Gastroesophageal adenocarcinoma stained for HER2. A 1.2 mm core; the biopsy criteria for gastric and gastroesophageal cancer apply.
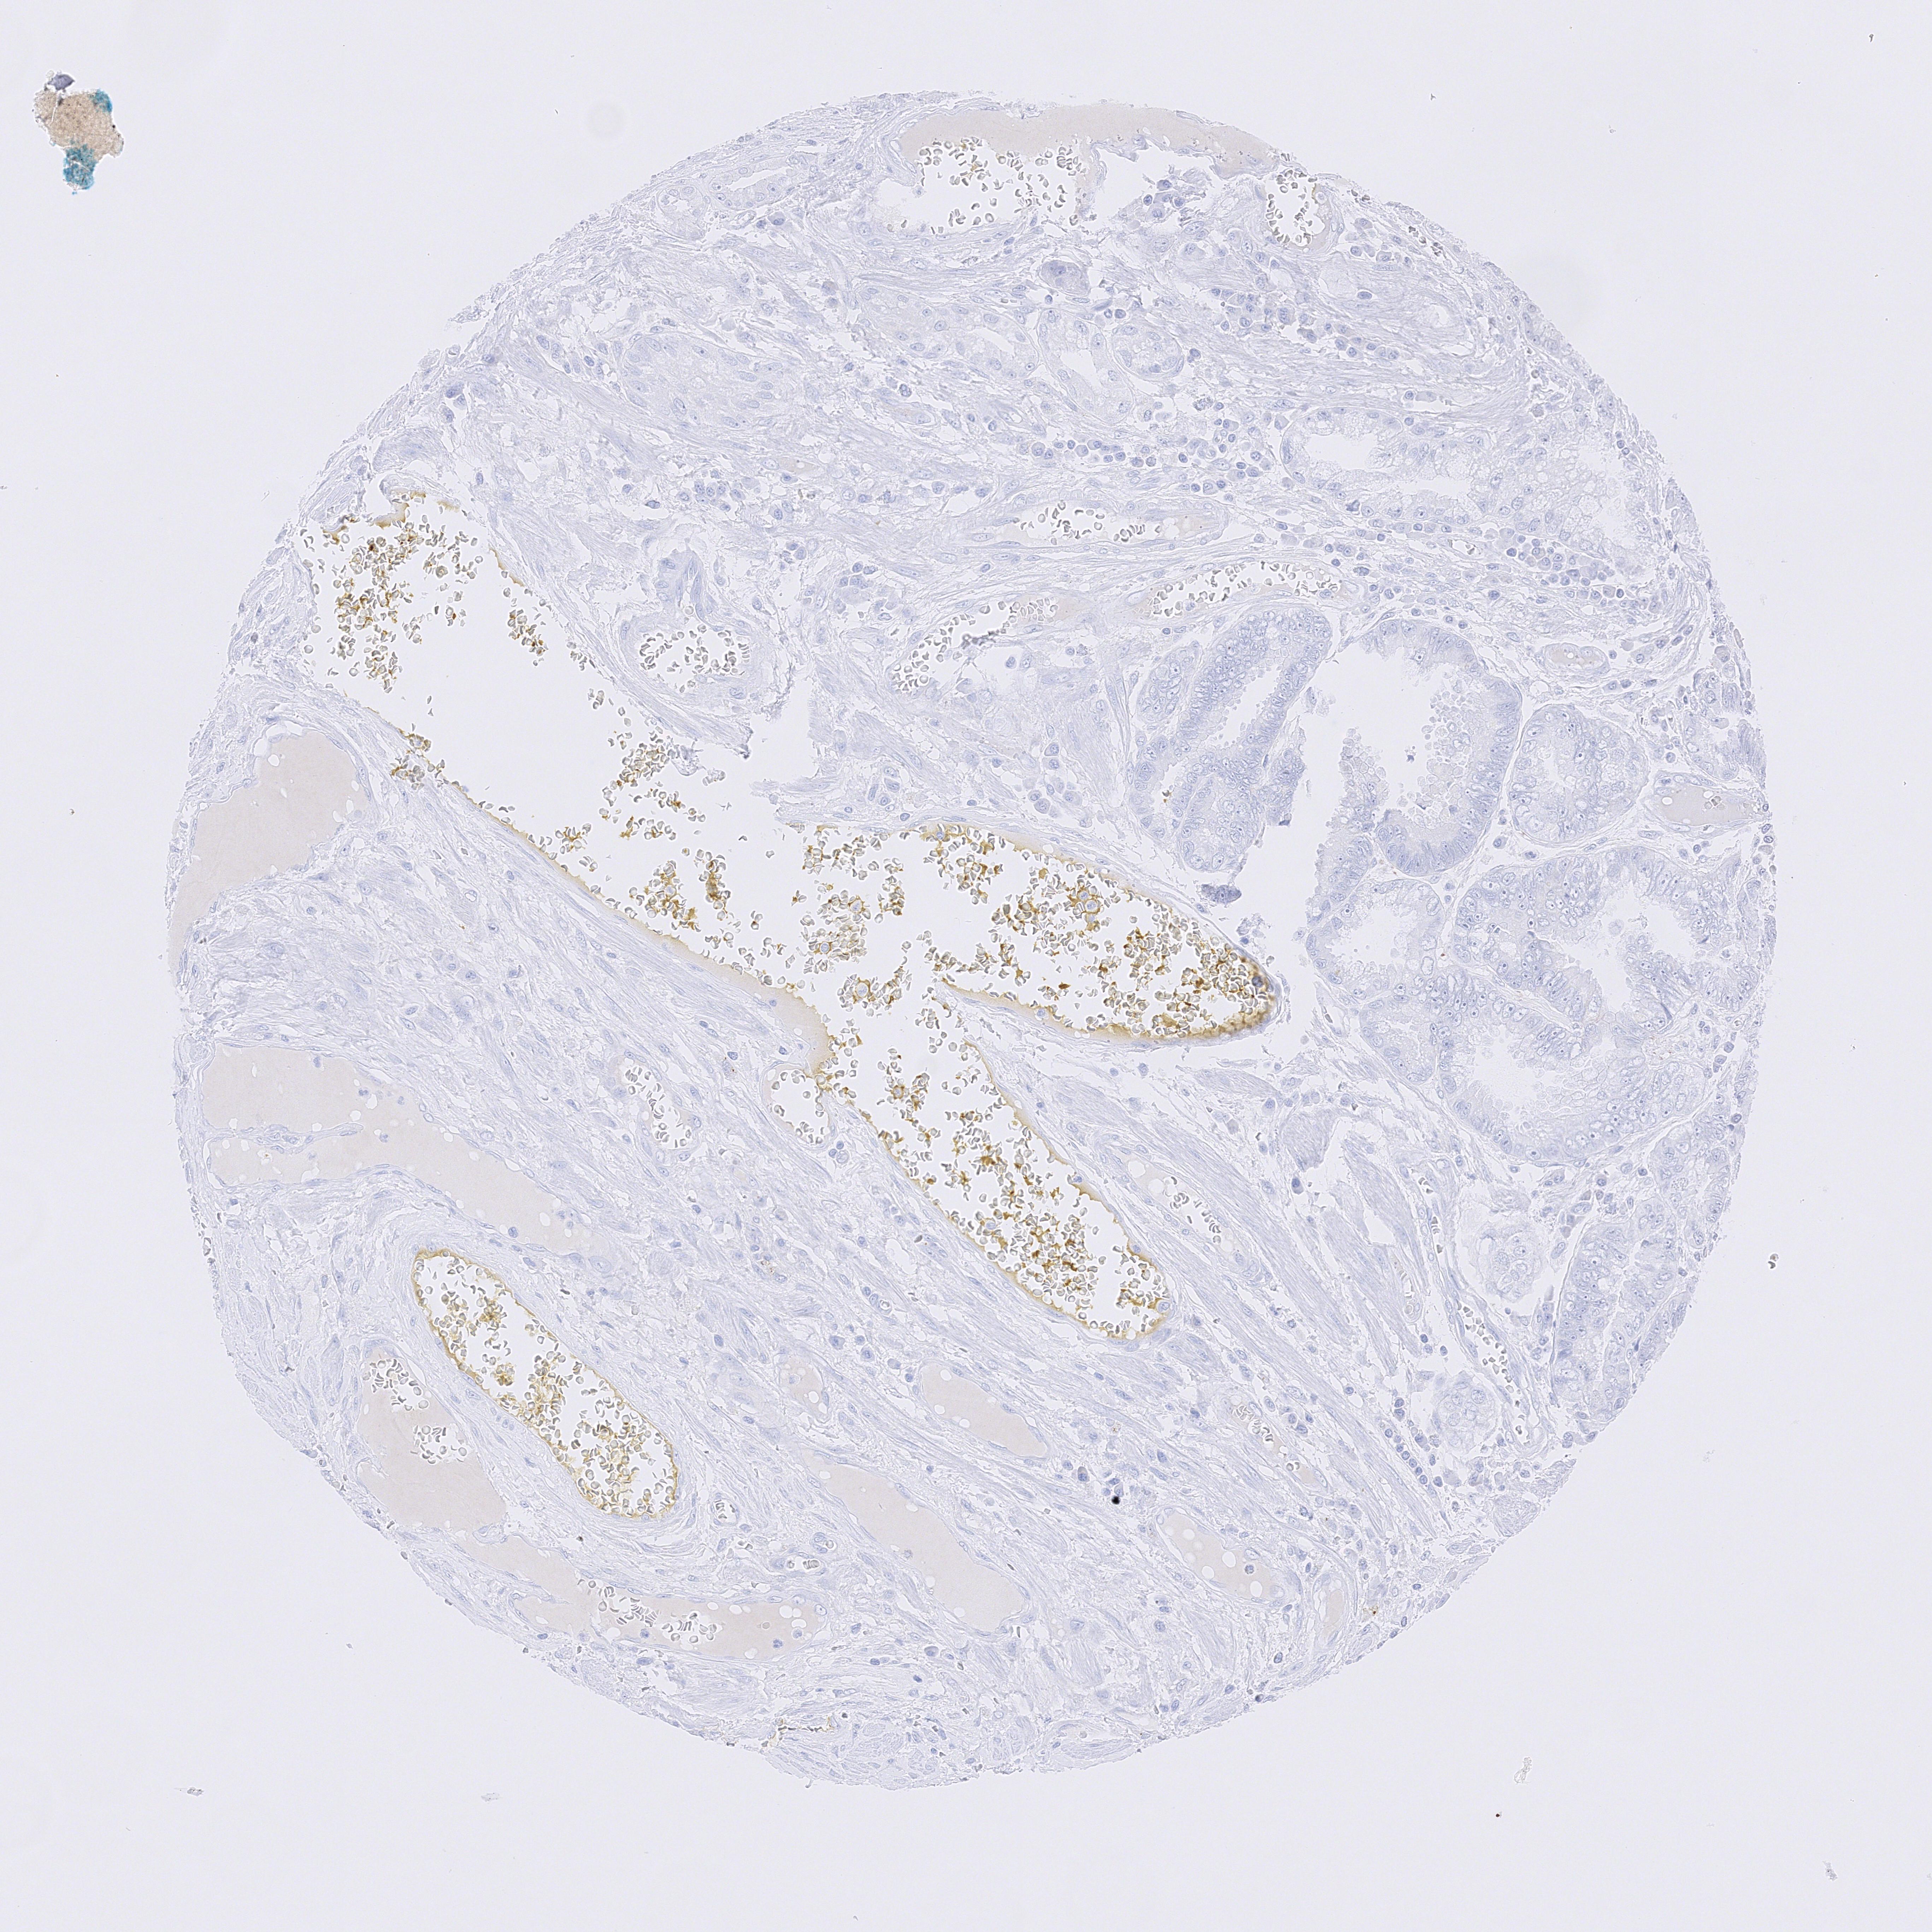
IHC score: 0
Interpretation: negative